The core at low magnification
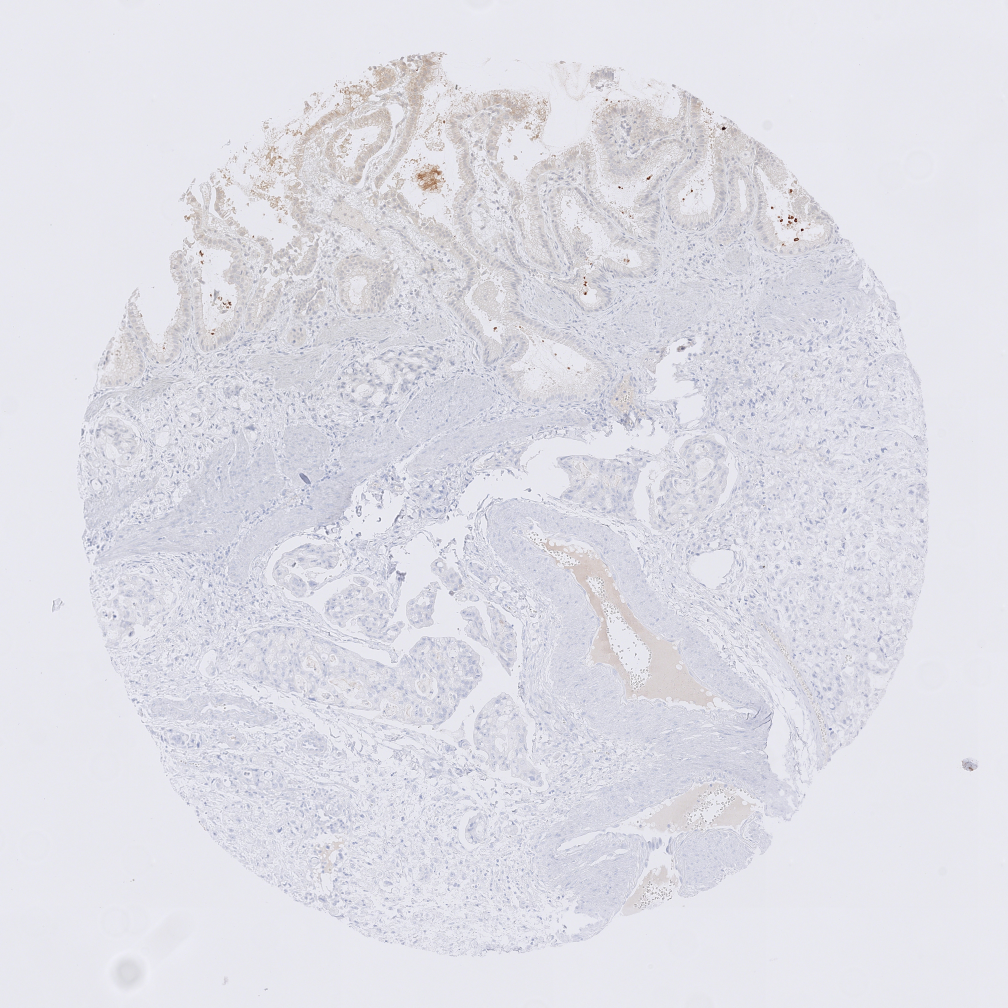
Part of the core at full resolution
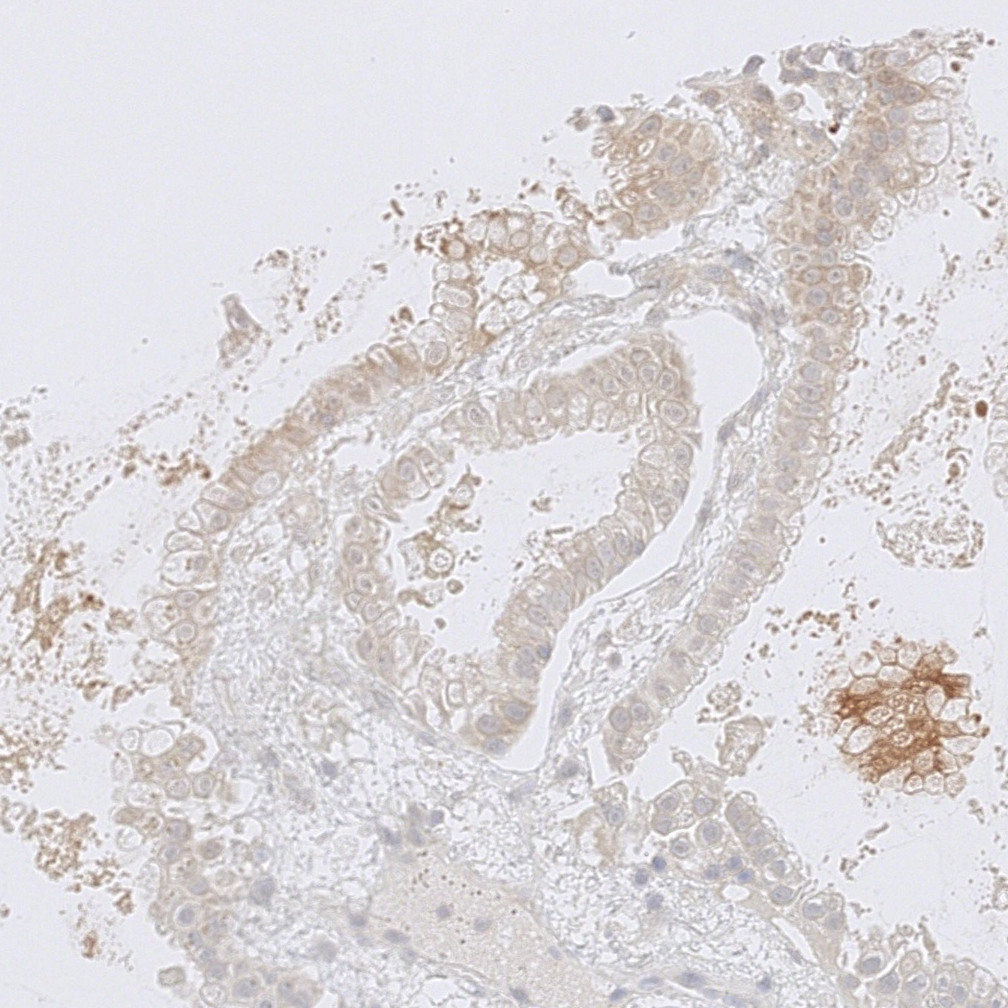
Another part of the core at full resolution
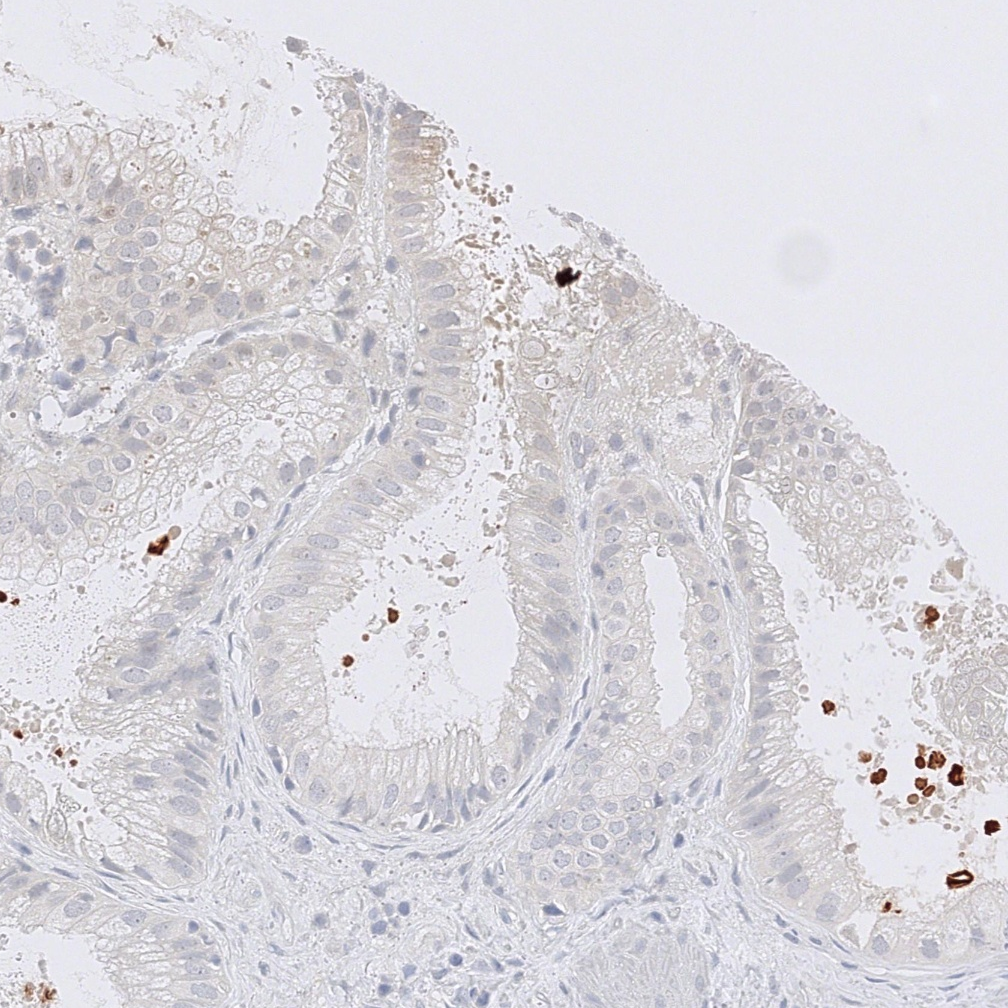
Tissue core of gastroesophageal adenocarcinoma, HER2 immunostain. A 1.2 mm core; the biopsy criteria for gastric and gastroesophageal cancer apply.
{"her2_status": "negative"}